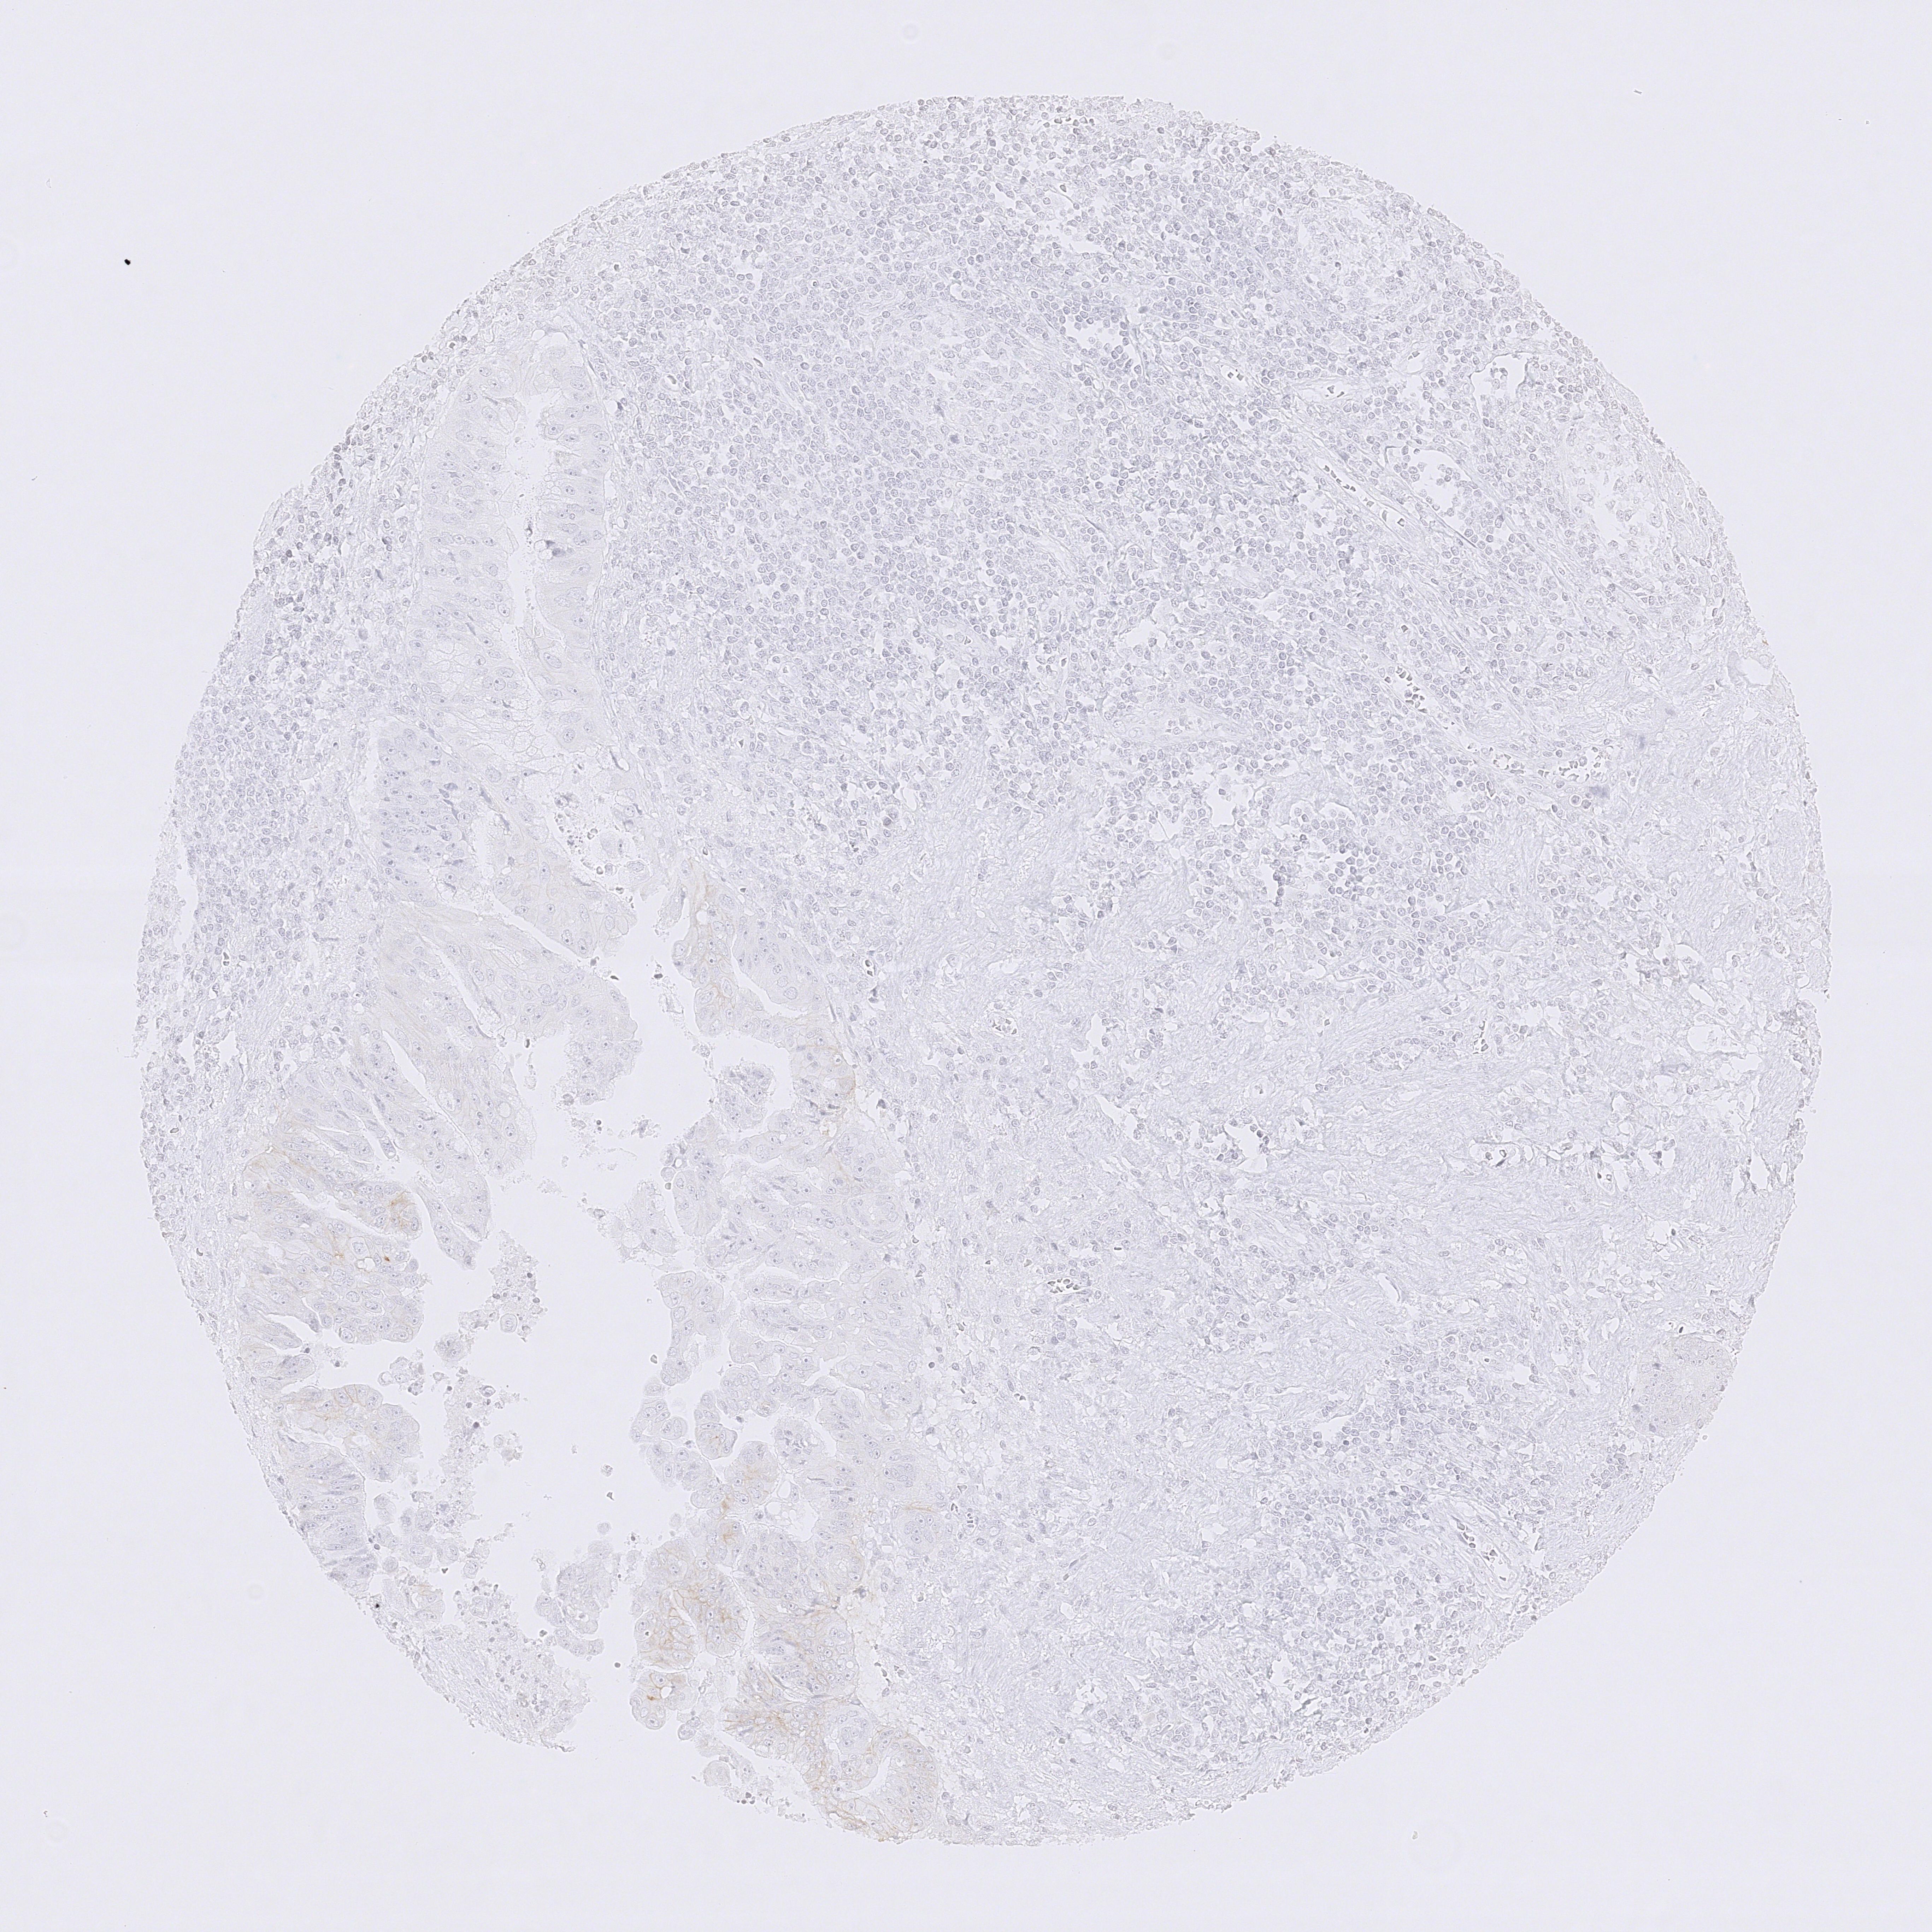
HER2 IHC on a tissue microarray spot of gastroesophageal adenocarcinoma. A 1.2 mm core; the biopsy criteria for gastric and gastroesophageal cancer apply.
HER2 IHC score: 0 (negative).